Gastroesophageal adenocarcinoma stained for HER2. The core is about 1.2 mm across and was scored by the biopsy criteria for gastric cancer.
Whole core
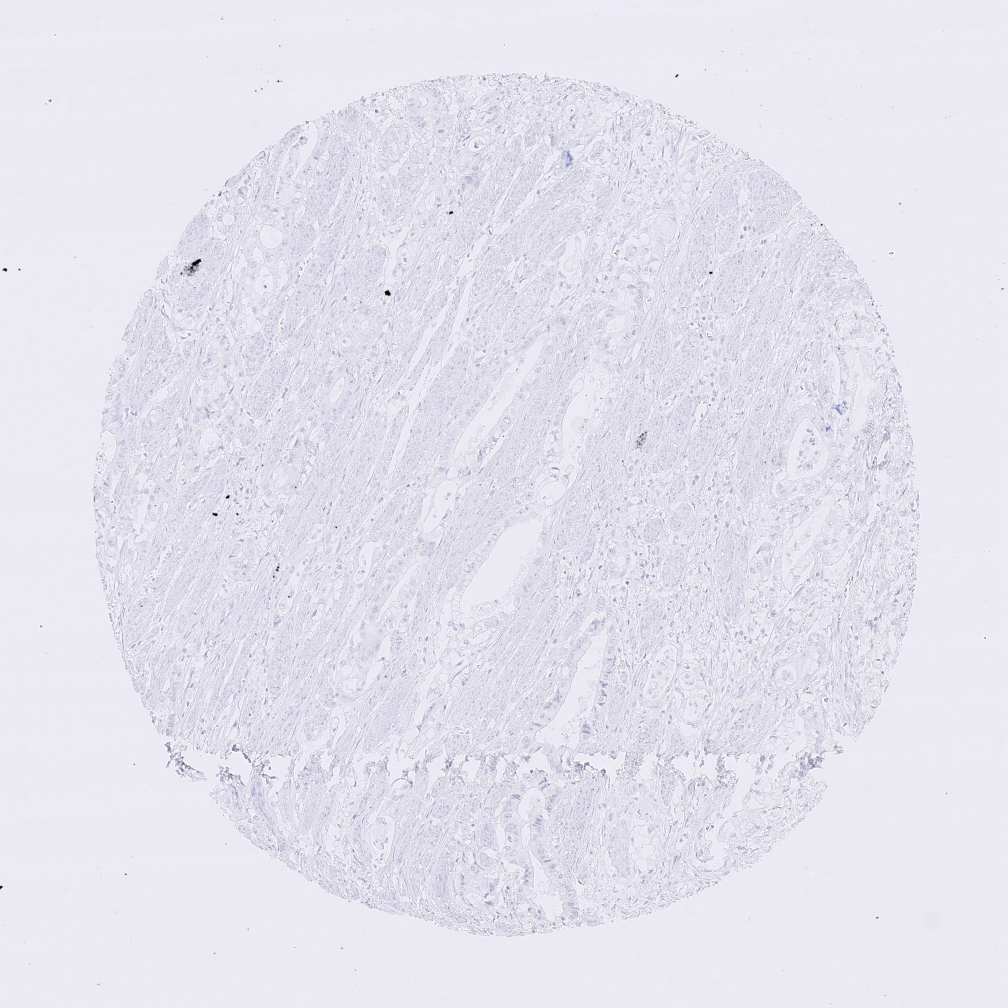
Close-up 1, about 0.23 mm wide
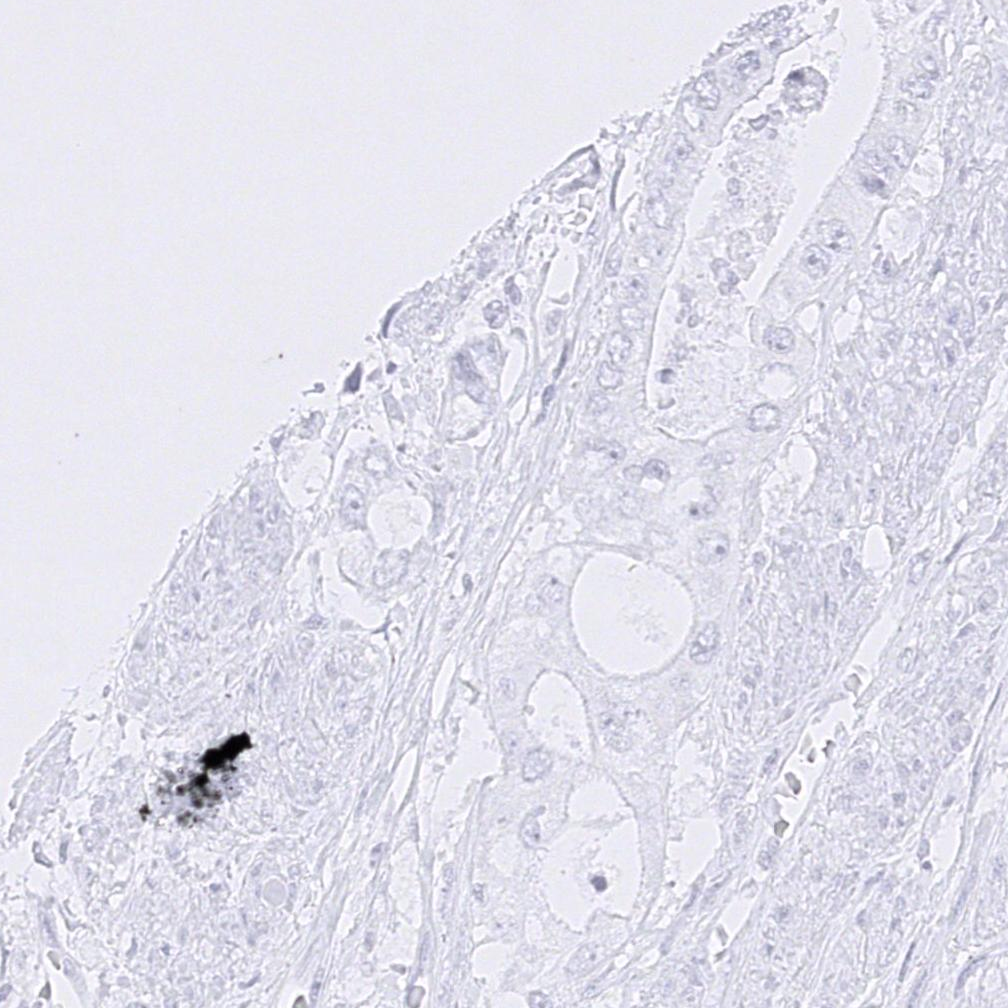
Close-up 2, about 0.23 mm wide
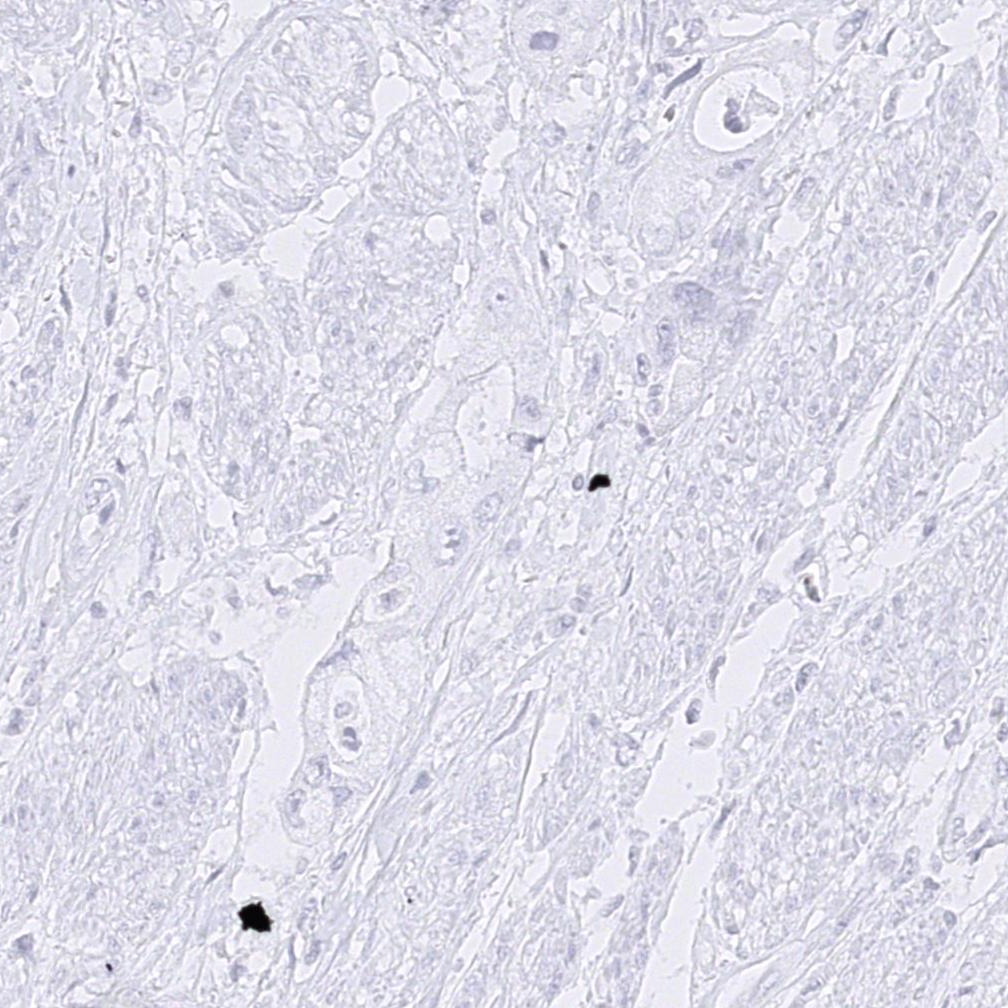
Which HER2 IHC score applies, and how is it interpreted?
HER2 IHC score: 0 (negative).